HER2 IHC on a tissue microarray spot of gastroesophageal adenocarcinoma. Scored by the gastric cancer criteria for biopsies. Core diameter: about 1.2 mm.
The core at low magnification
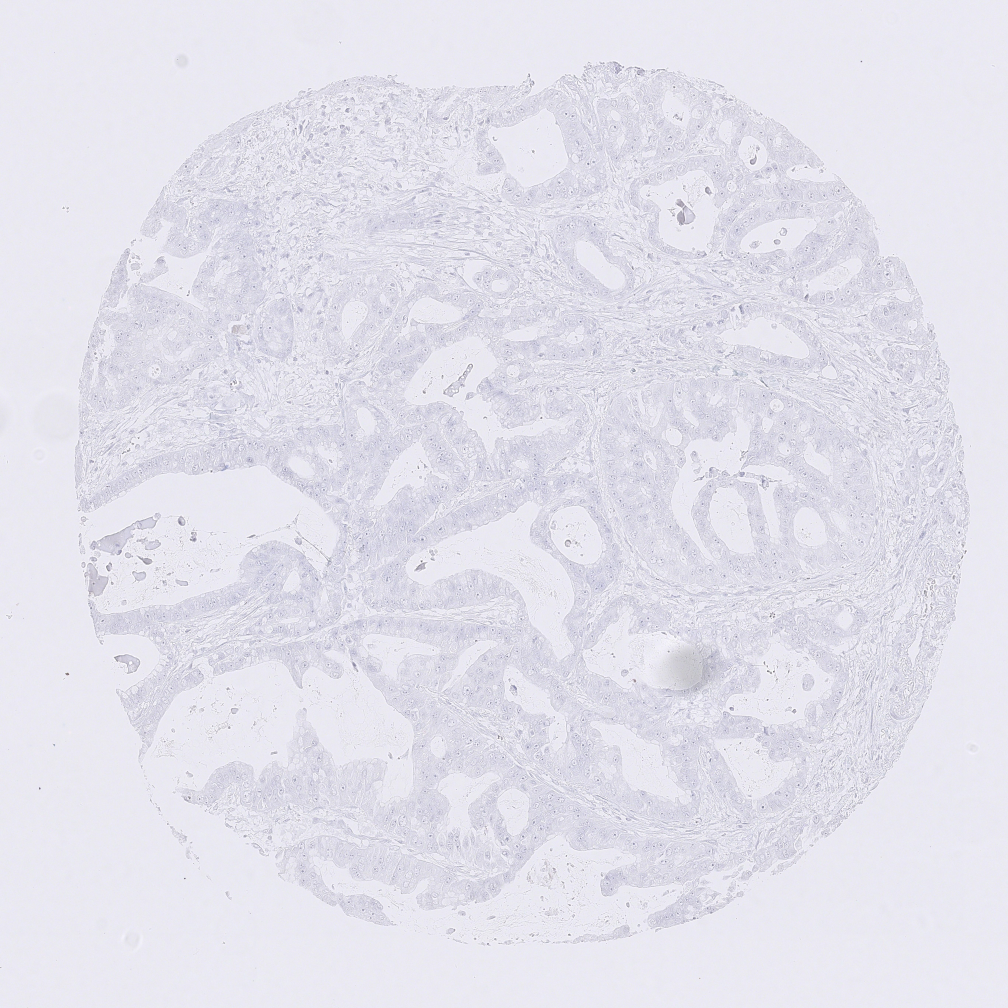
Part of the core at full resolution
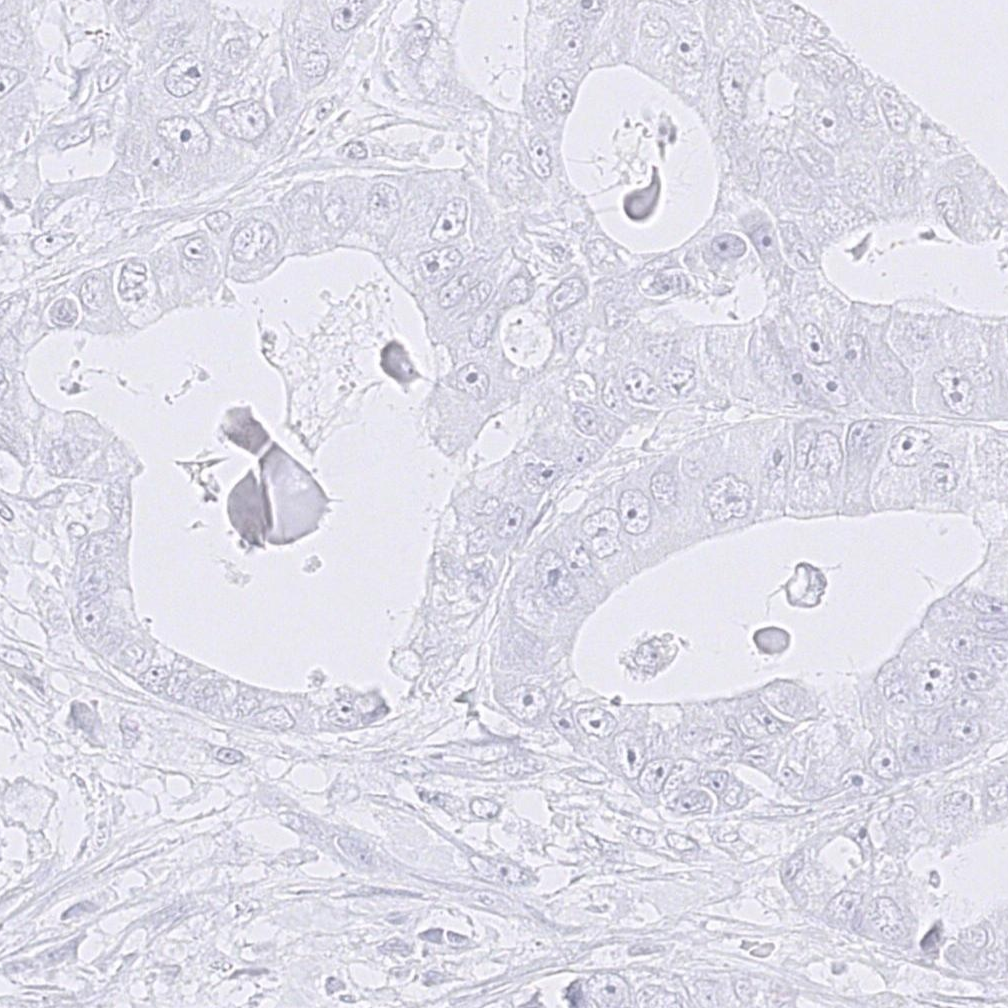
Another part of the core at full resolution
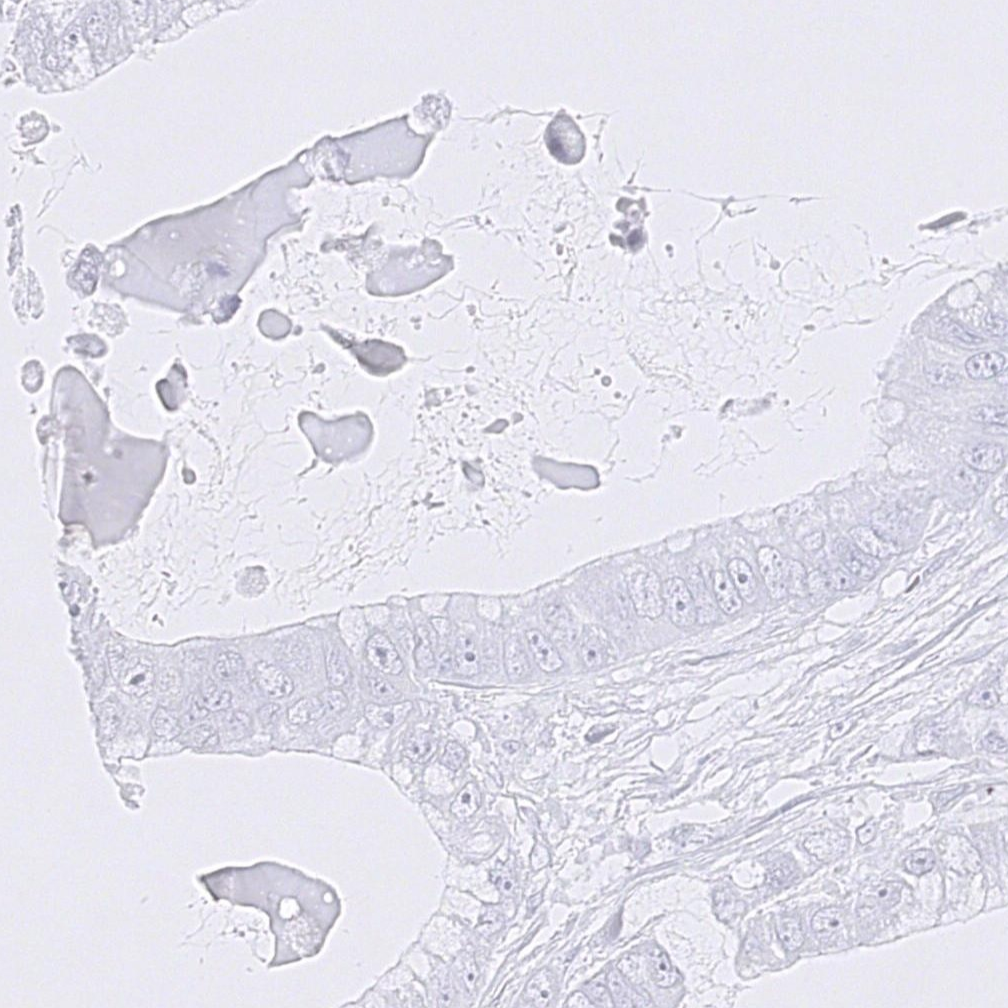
HER2 IHC score 0, defined as no group of 5 or more tumor cells with membrane staining. The result is negative.